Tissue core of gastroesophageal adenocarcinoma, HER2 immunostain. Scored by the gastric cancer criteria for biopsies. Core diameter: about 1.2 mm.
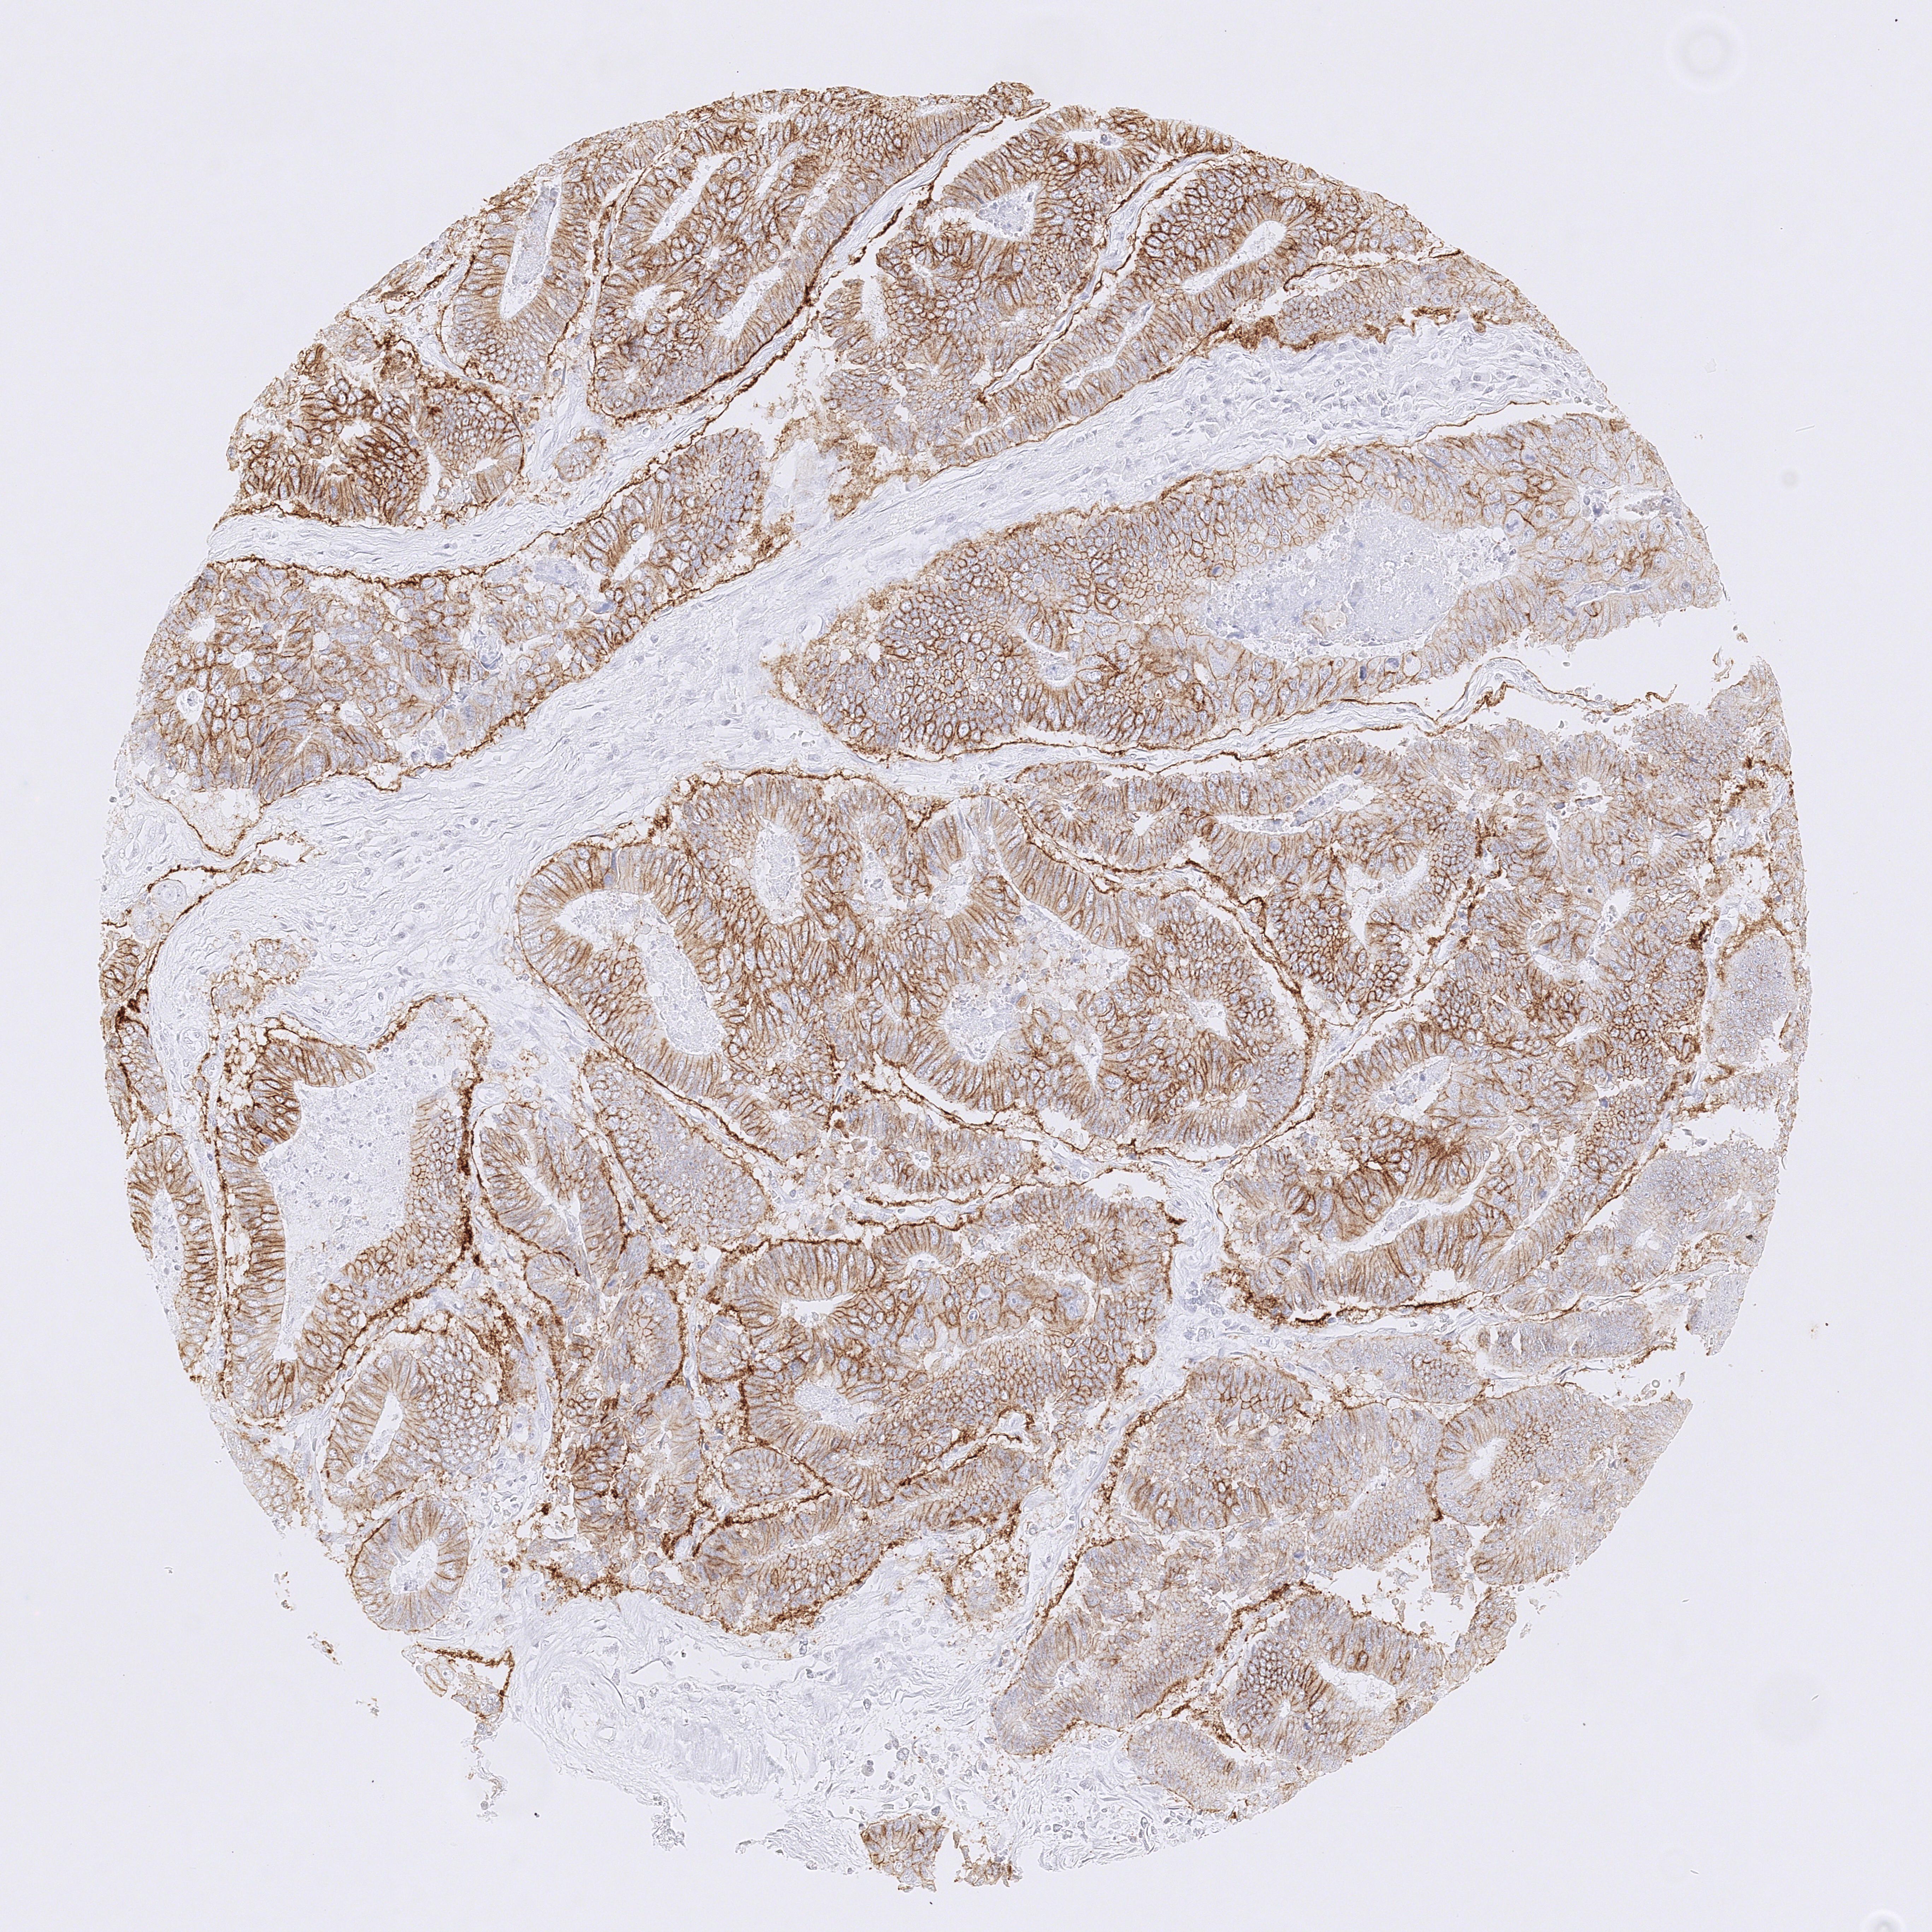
HER2 IHC score: 3+
Interpretation: positive